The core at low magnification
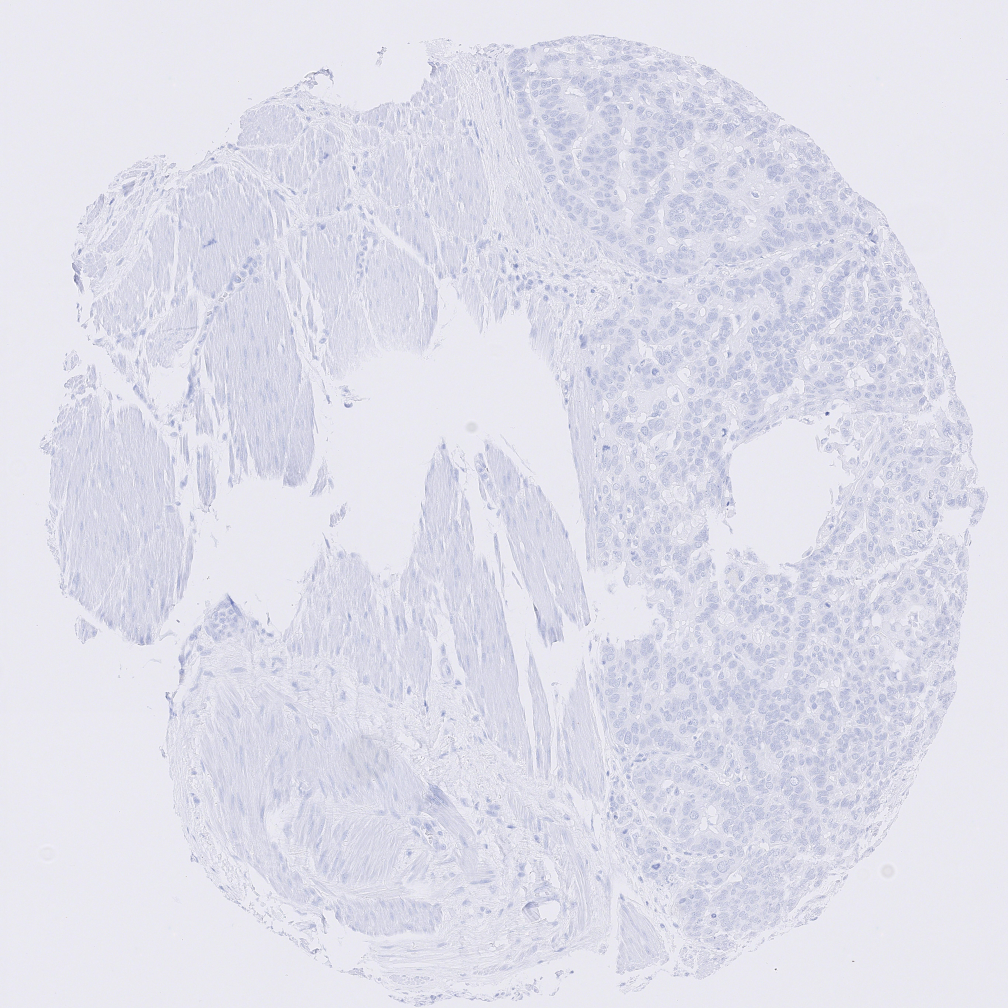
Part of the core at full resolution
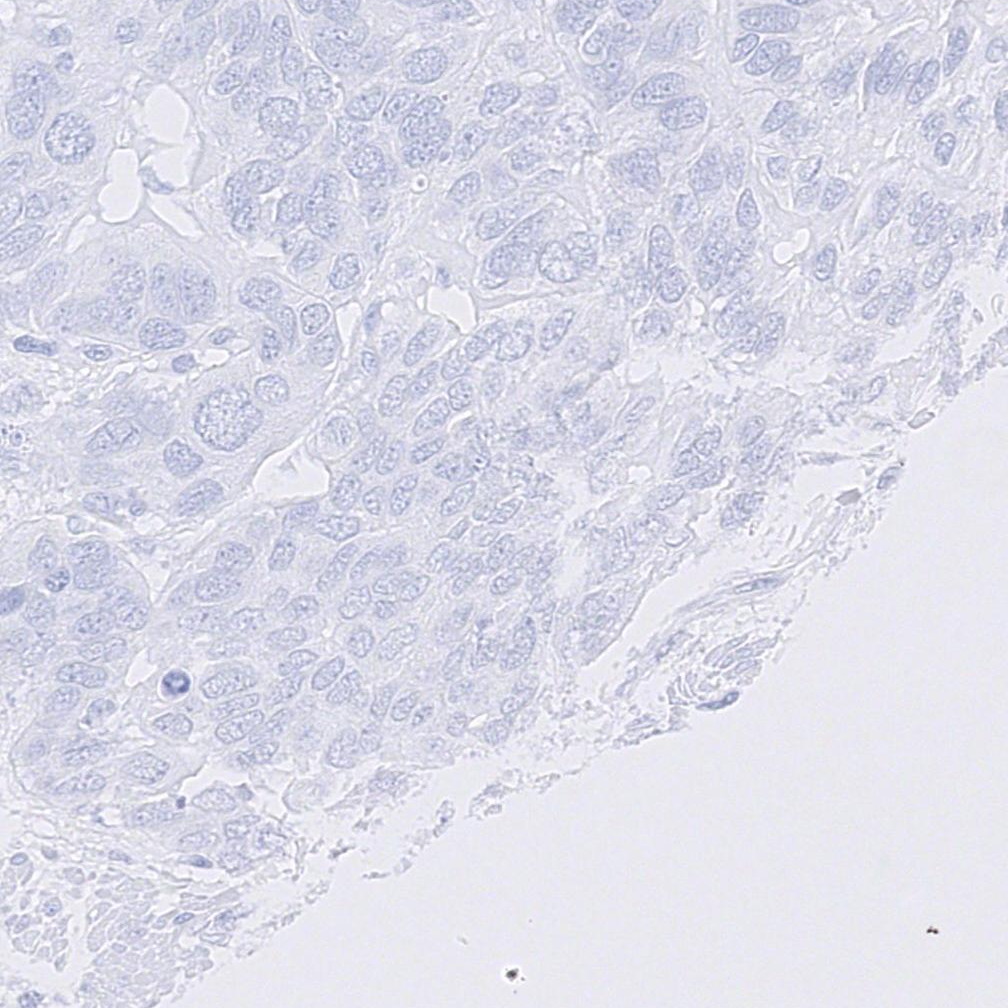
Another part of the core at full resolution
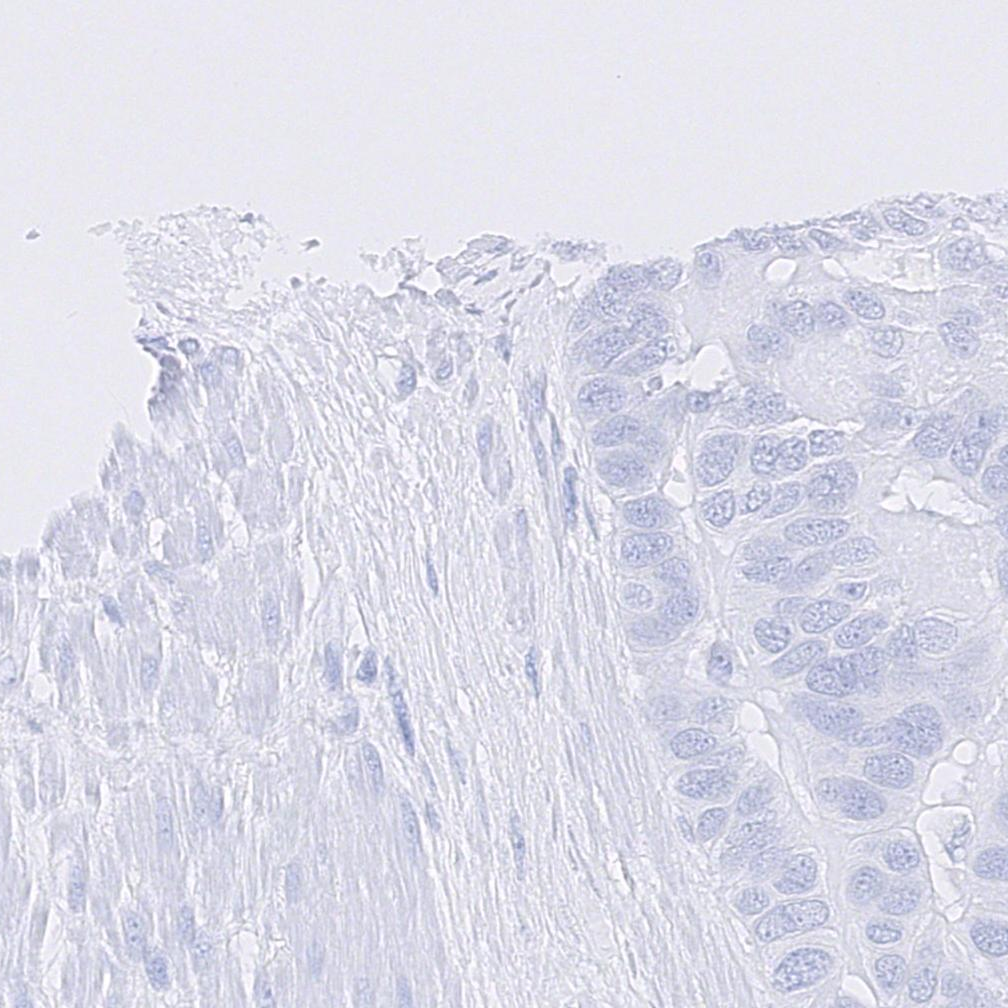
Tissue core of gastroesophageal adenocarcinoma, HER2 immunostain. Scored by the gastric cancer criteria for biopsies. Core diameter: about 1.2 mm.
HER2 score: 0, negative. This score means no group of 5 or more tumor cells with membrane staining.